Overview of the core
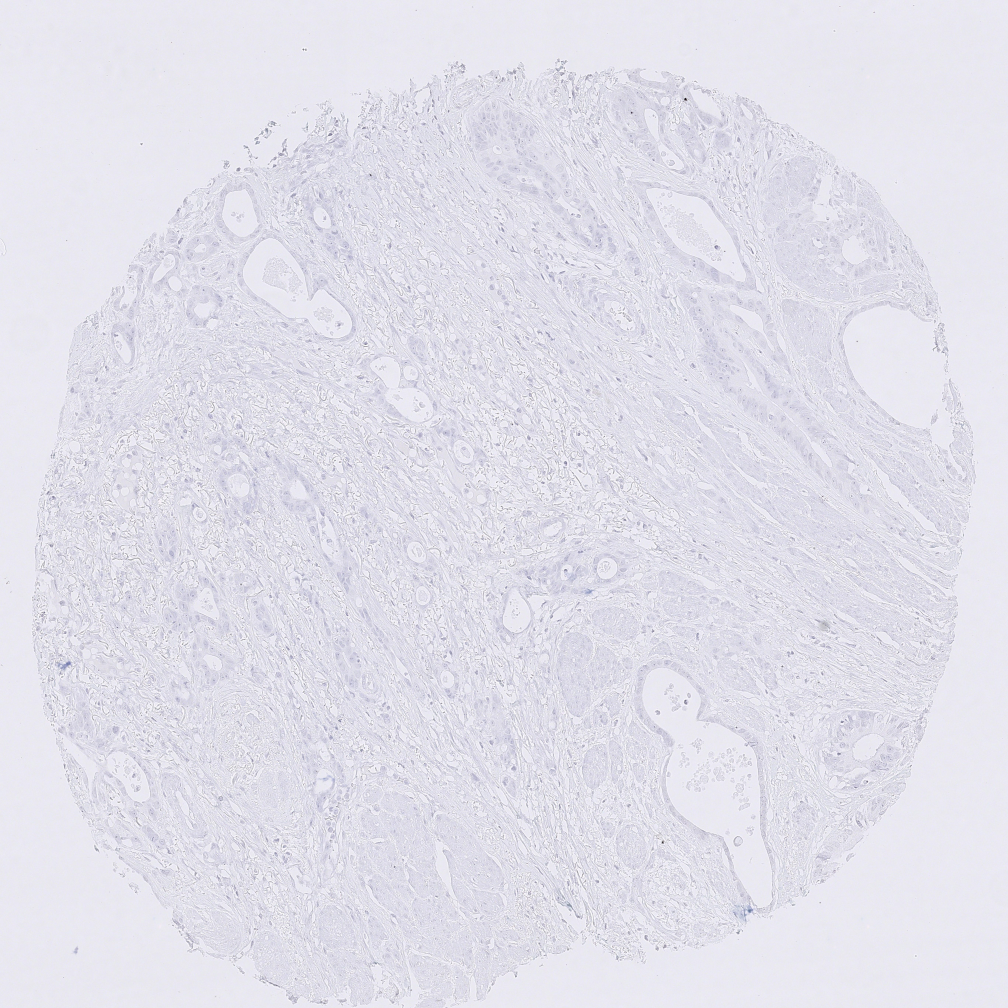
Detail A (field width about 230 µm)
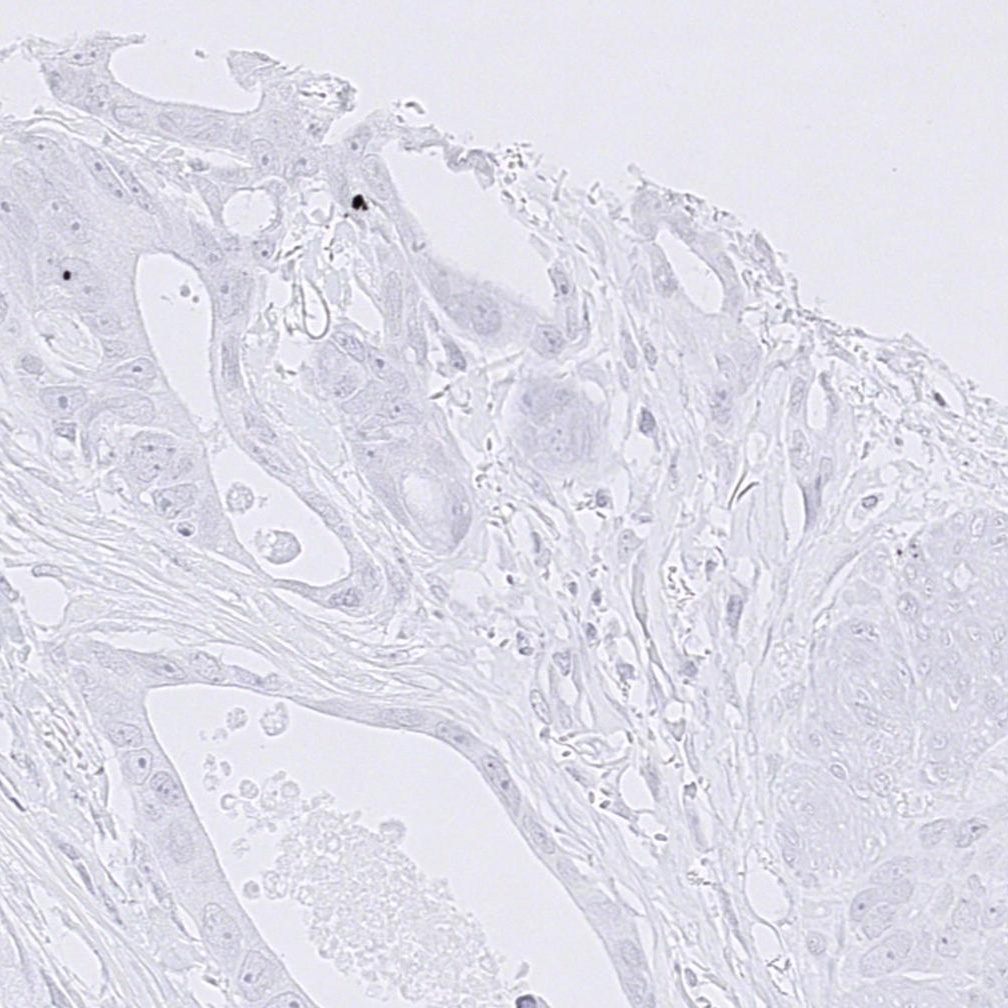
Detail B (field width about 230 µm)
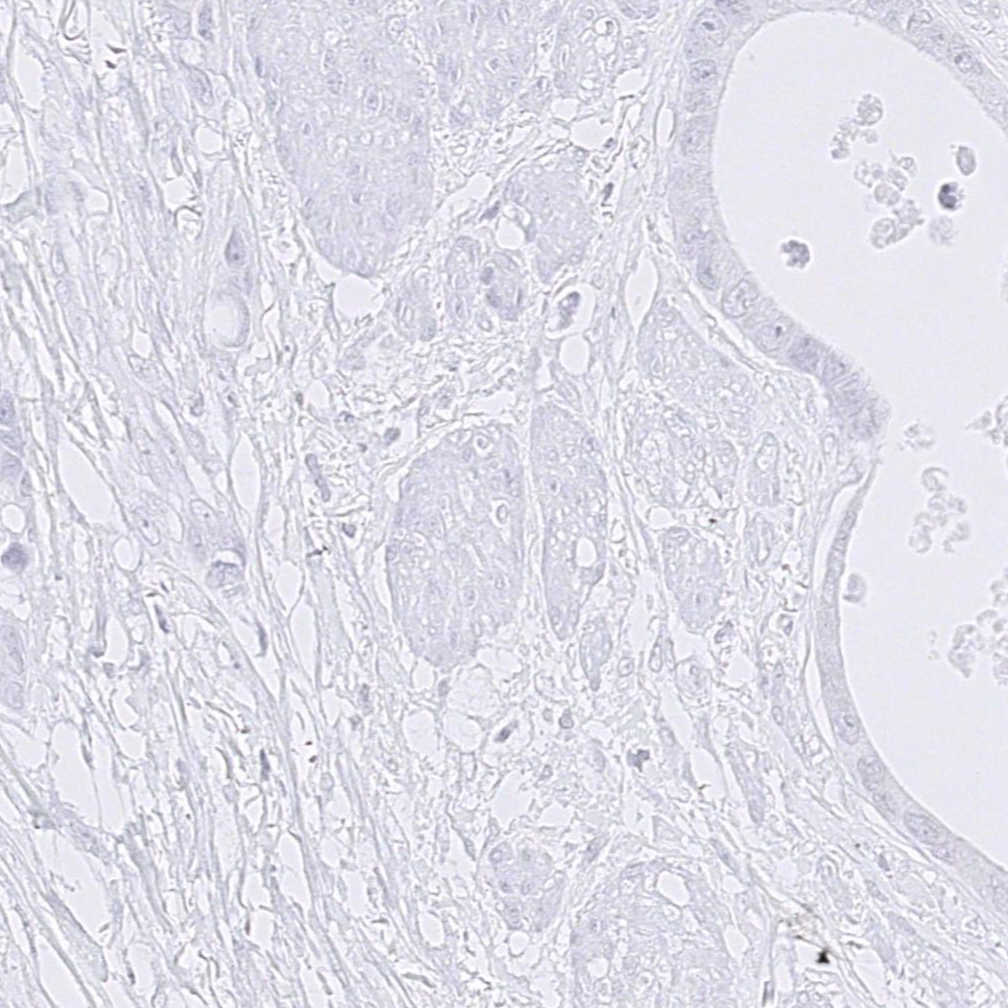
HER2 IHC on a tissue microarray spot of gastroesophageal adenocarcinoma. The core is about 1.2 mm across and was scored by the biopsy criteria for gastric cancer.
IHC score: 0
Interpretation: negative